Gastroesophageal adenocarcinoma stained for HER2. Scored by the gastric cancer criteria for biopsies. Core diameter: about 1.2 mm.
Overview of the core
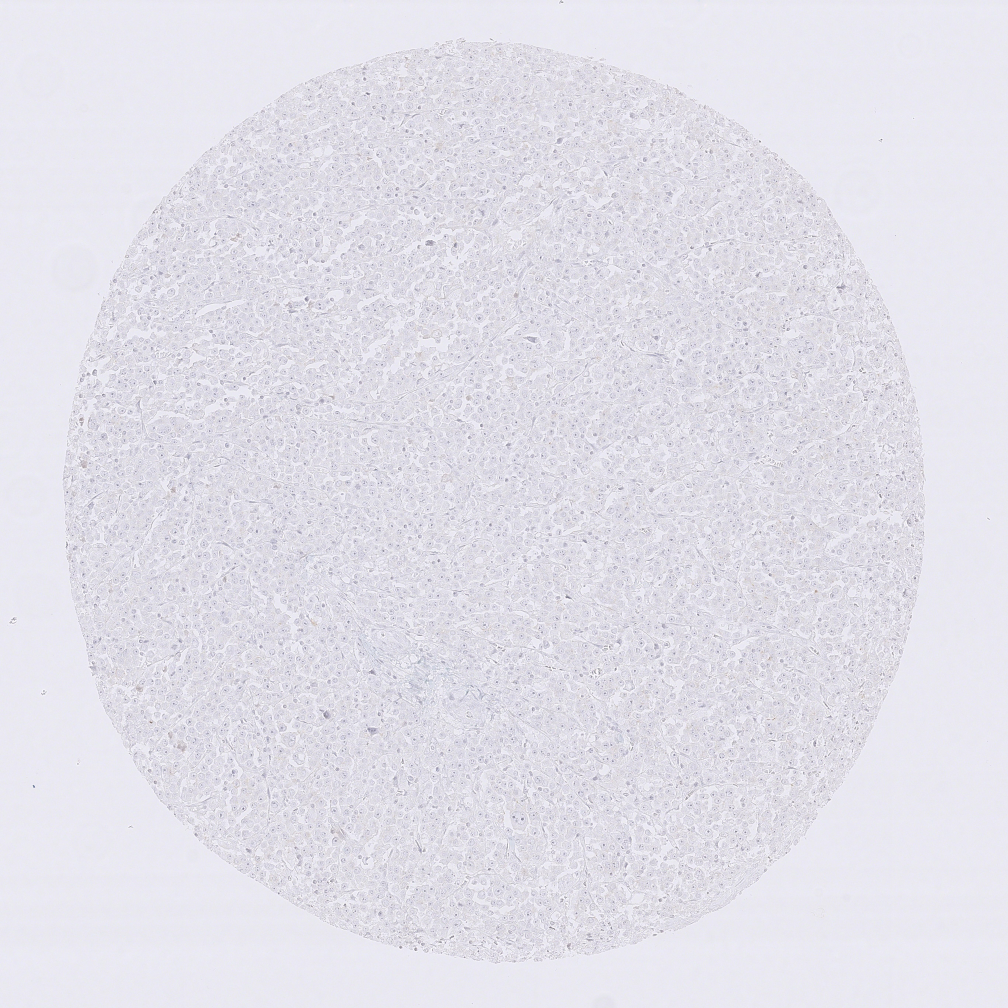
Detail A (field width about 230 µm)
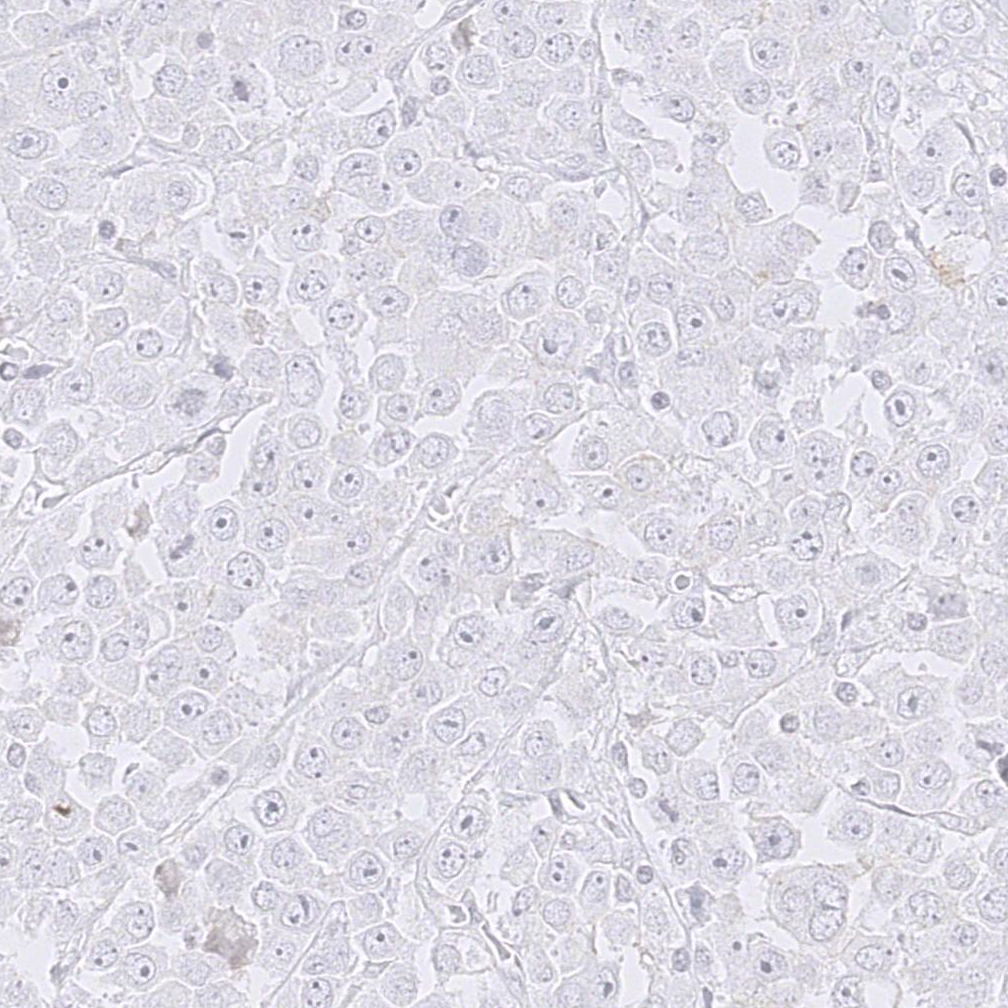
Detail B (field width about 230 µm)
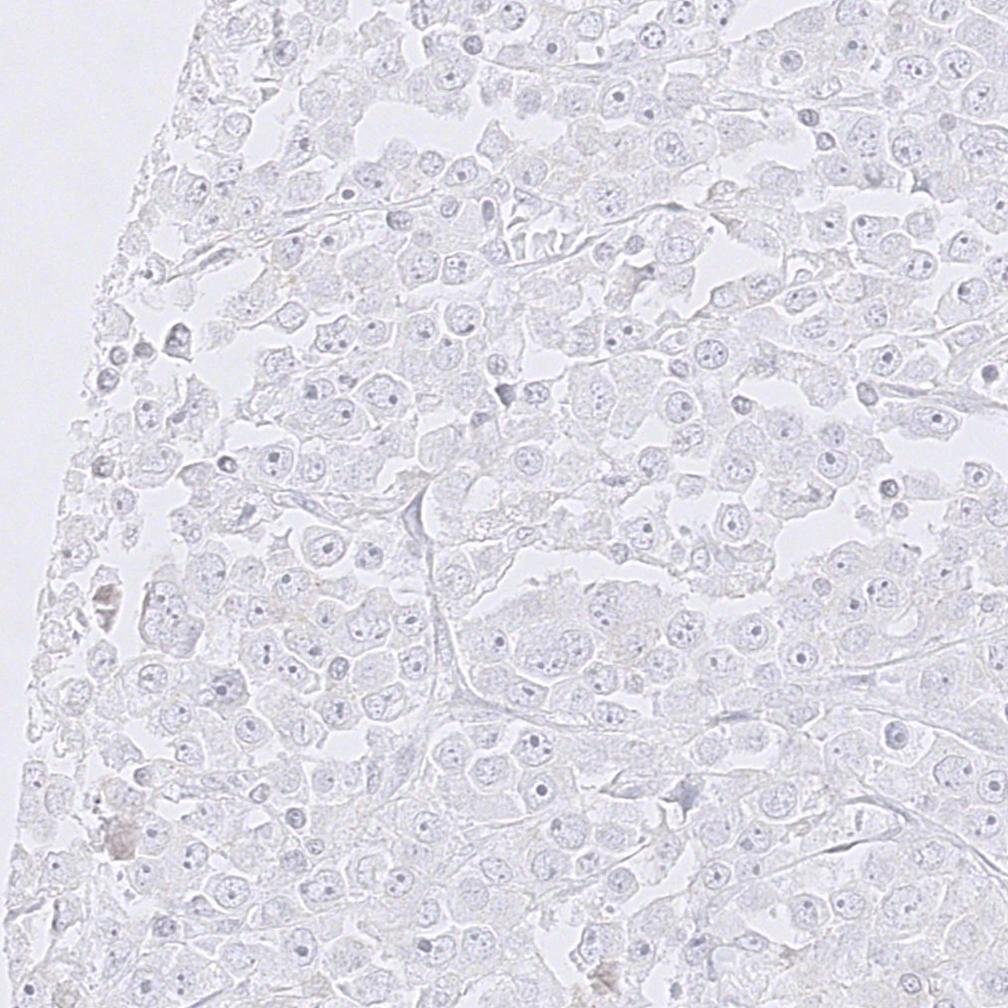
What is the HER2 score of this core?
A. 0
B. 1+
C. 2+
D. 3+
A. 0